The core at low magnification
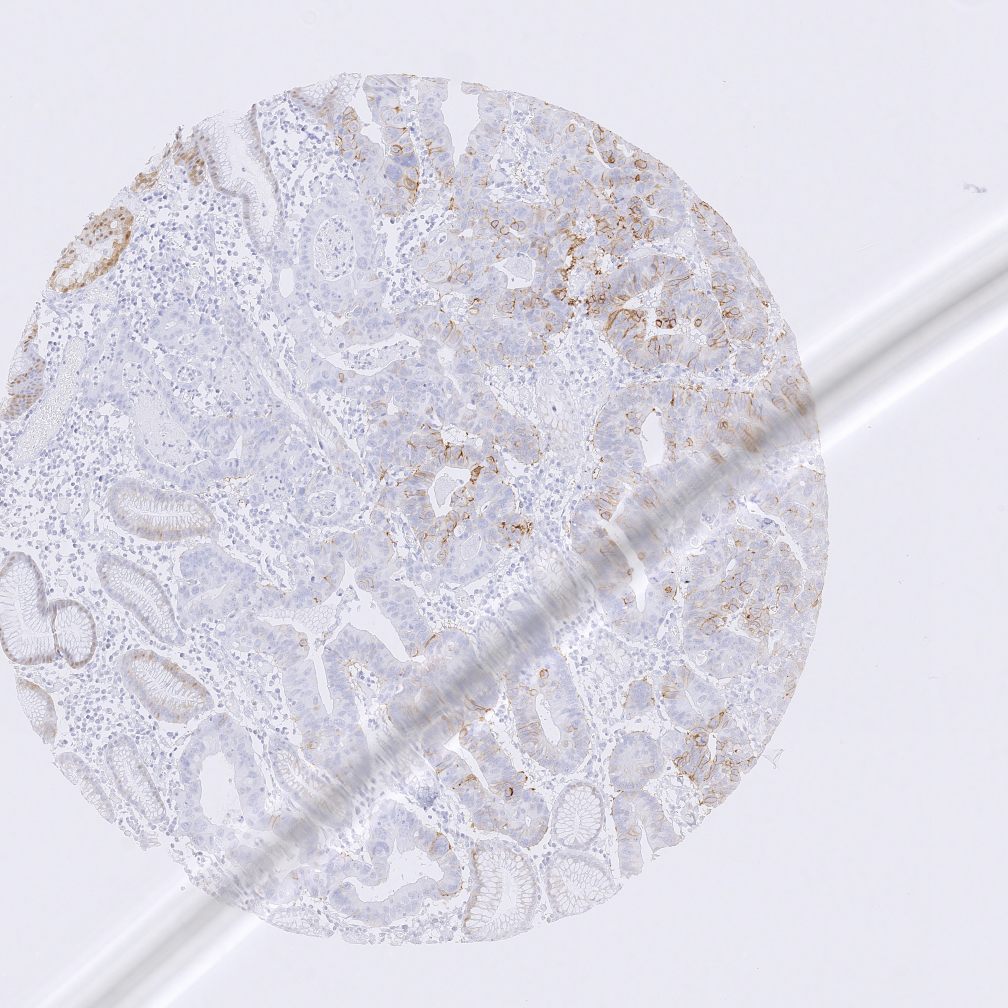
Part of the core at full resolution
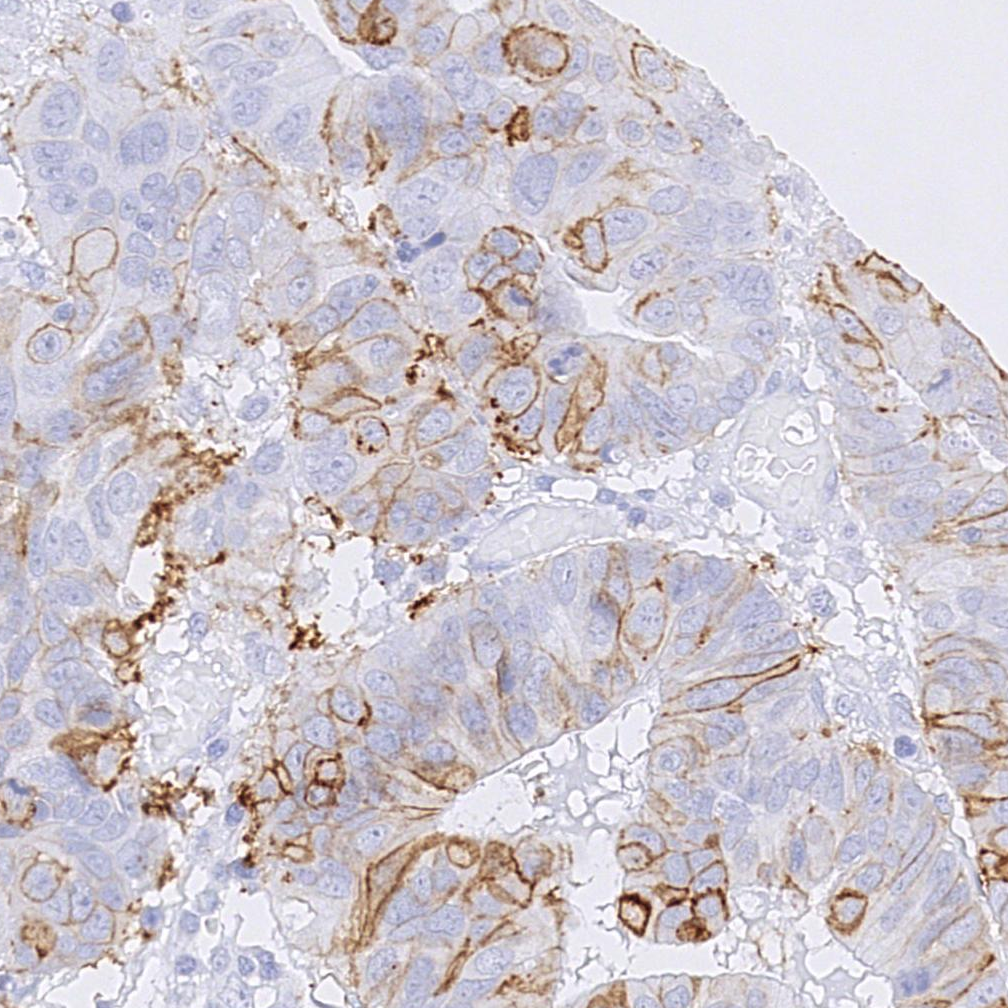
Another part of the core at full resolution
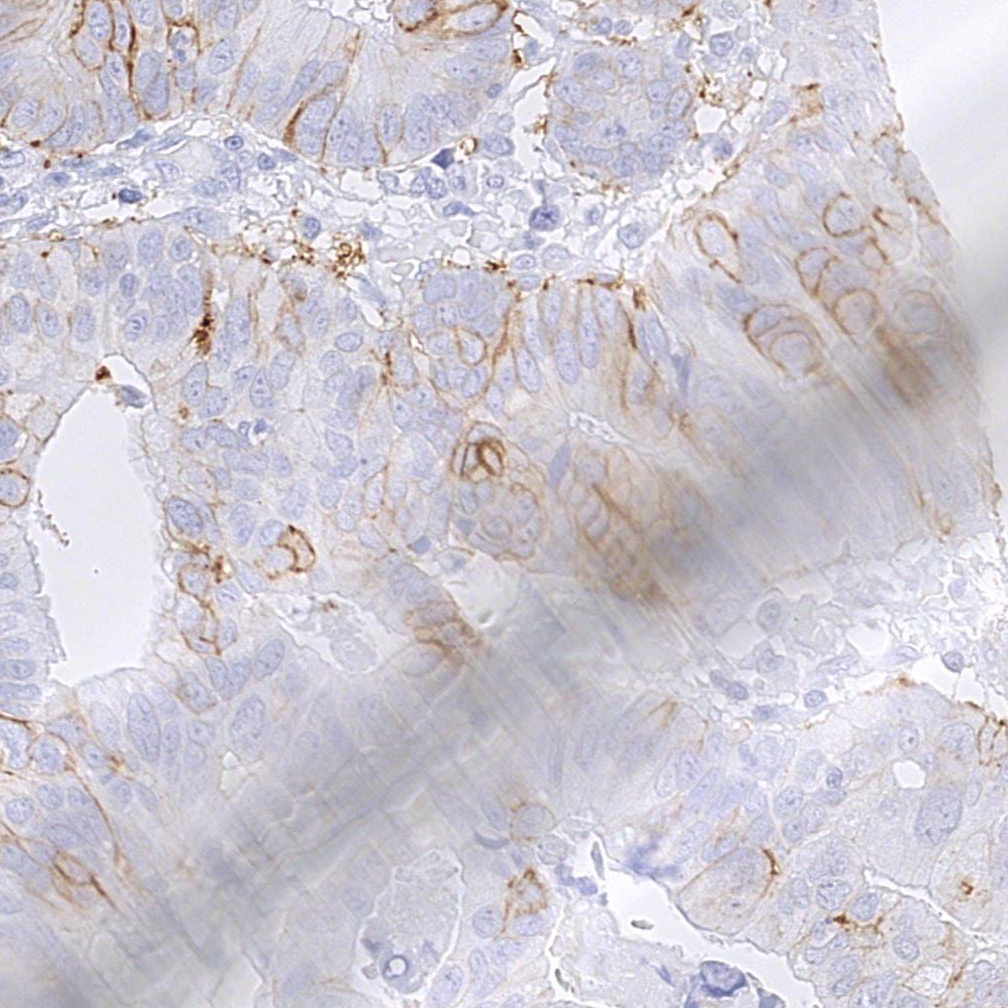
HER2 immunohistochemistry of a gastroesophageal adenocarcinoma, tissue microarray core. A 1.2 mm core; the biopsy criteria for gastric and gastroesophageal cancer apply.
HER2 IHC score: 2+
Interpretation: equivocal. In situ hybridization is needed.
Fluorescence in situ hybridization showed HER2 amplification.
IHC 2+ with this result gives a final HER2 status of positive.